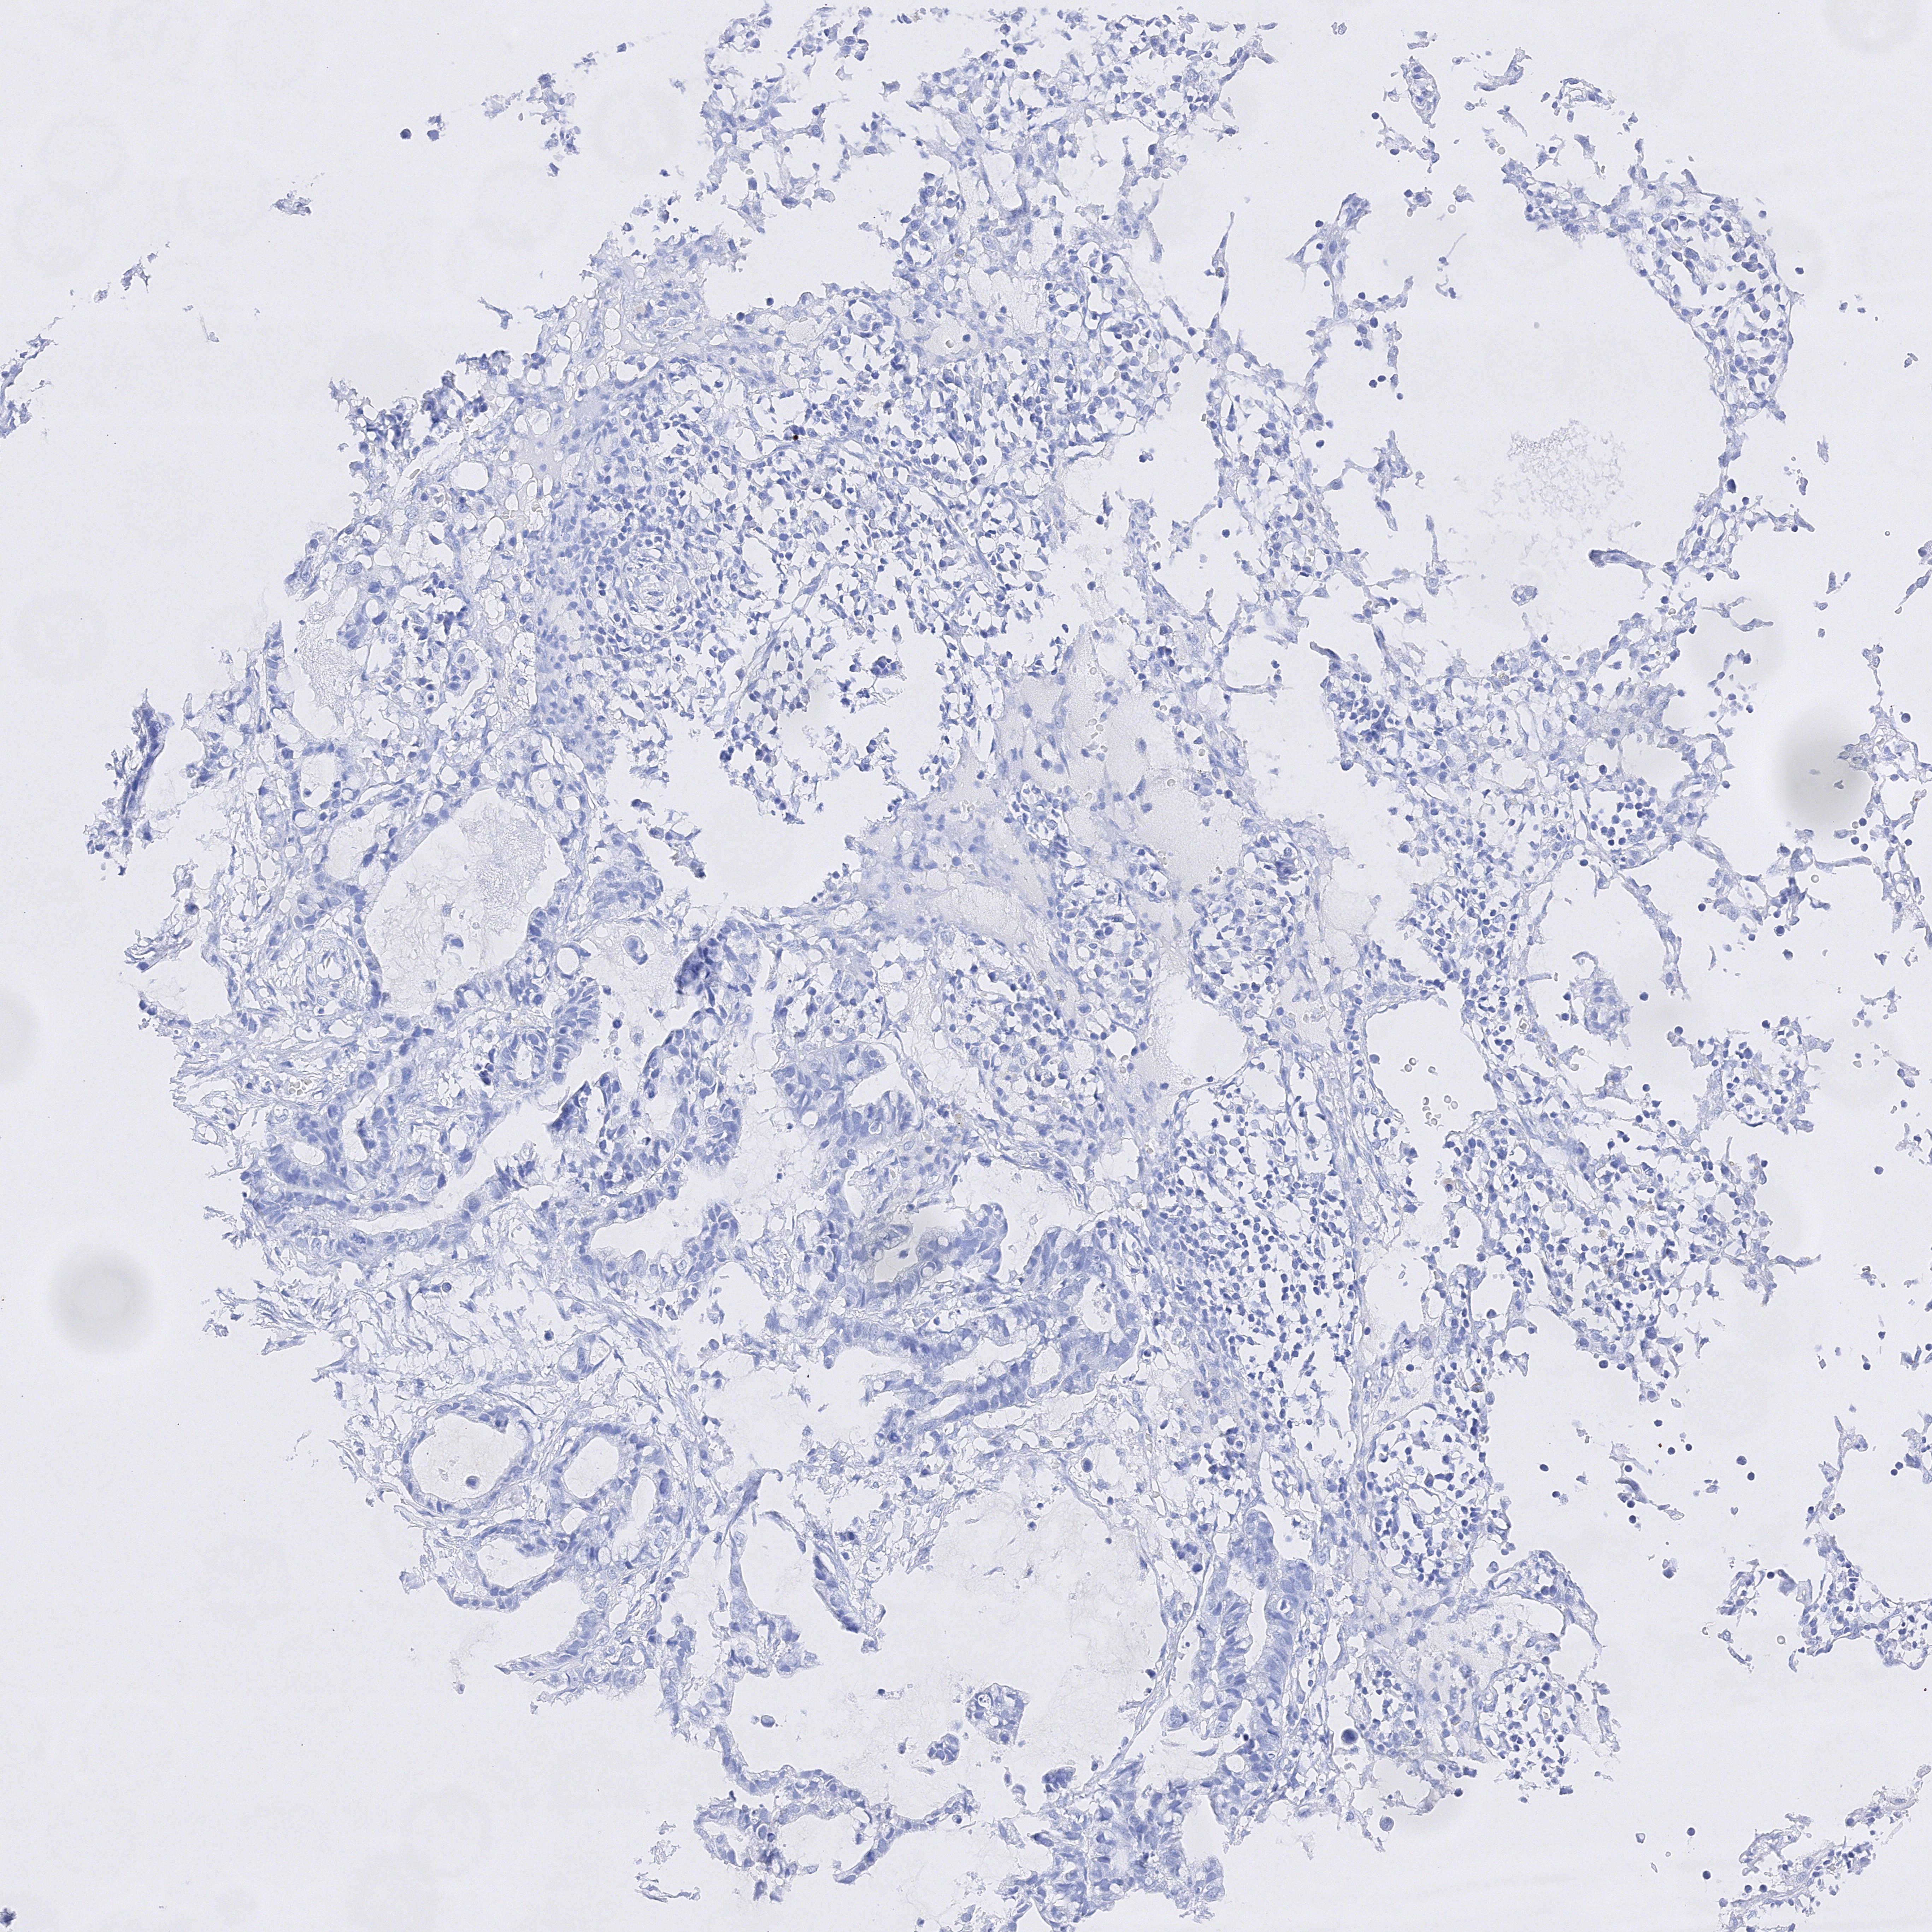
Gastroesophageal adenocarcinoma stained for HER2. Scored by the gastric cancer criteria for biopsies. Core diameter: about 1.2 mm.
HER2 status: negative.